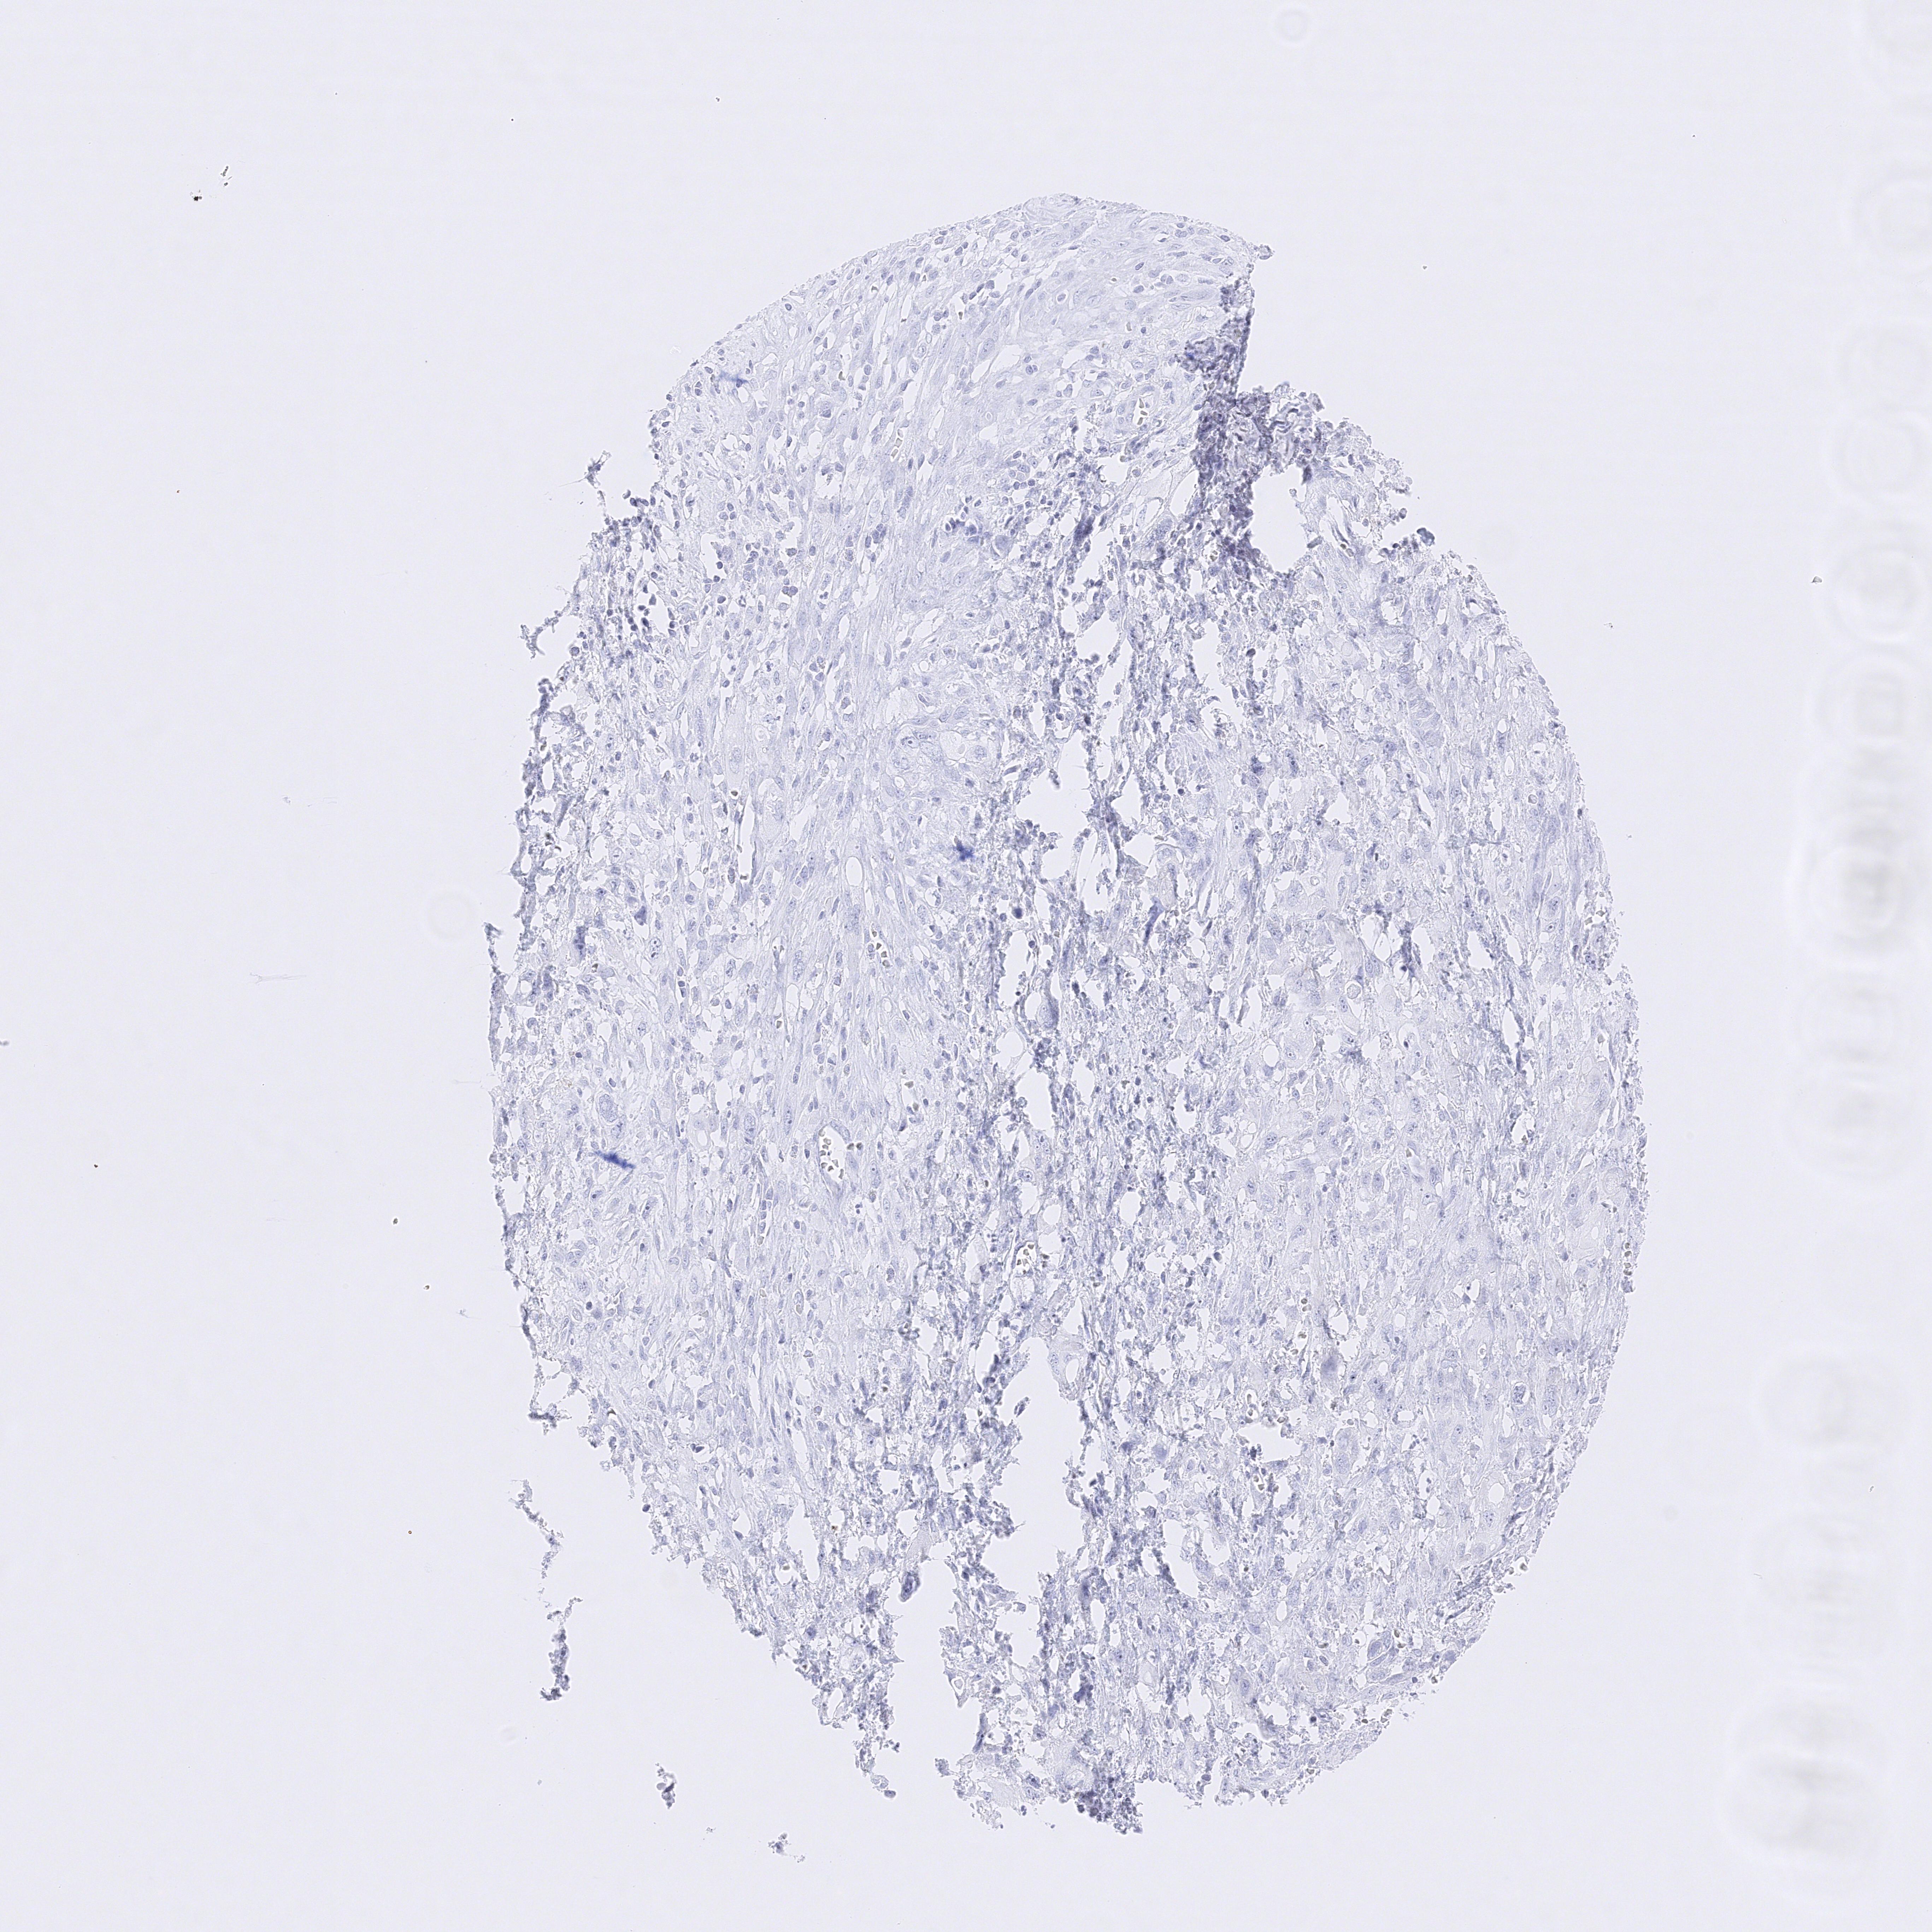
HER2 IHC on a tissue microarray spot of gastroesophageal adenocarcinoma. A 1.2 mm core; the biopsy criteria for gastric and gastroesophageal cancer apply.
HER2 score: 0
Interpretation: negative